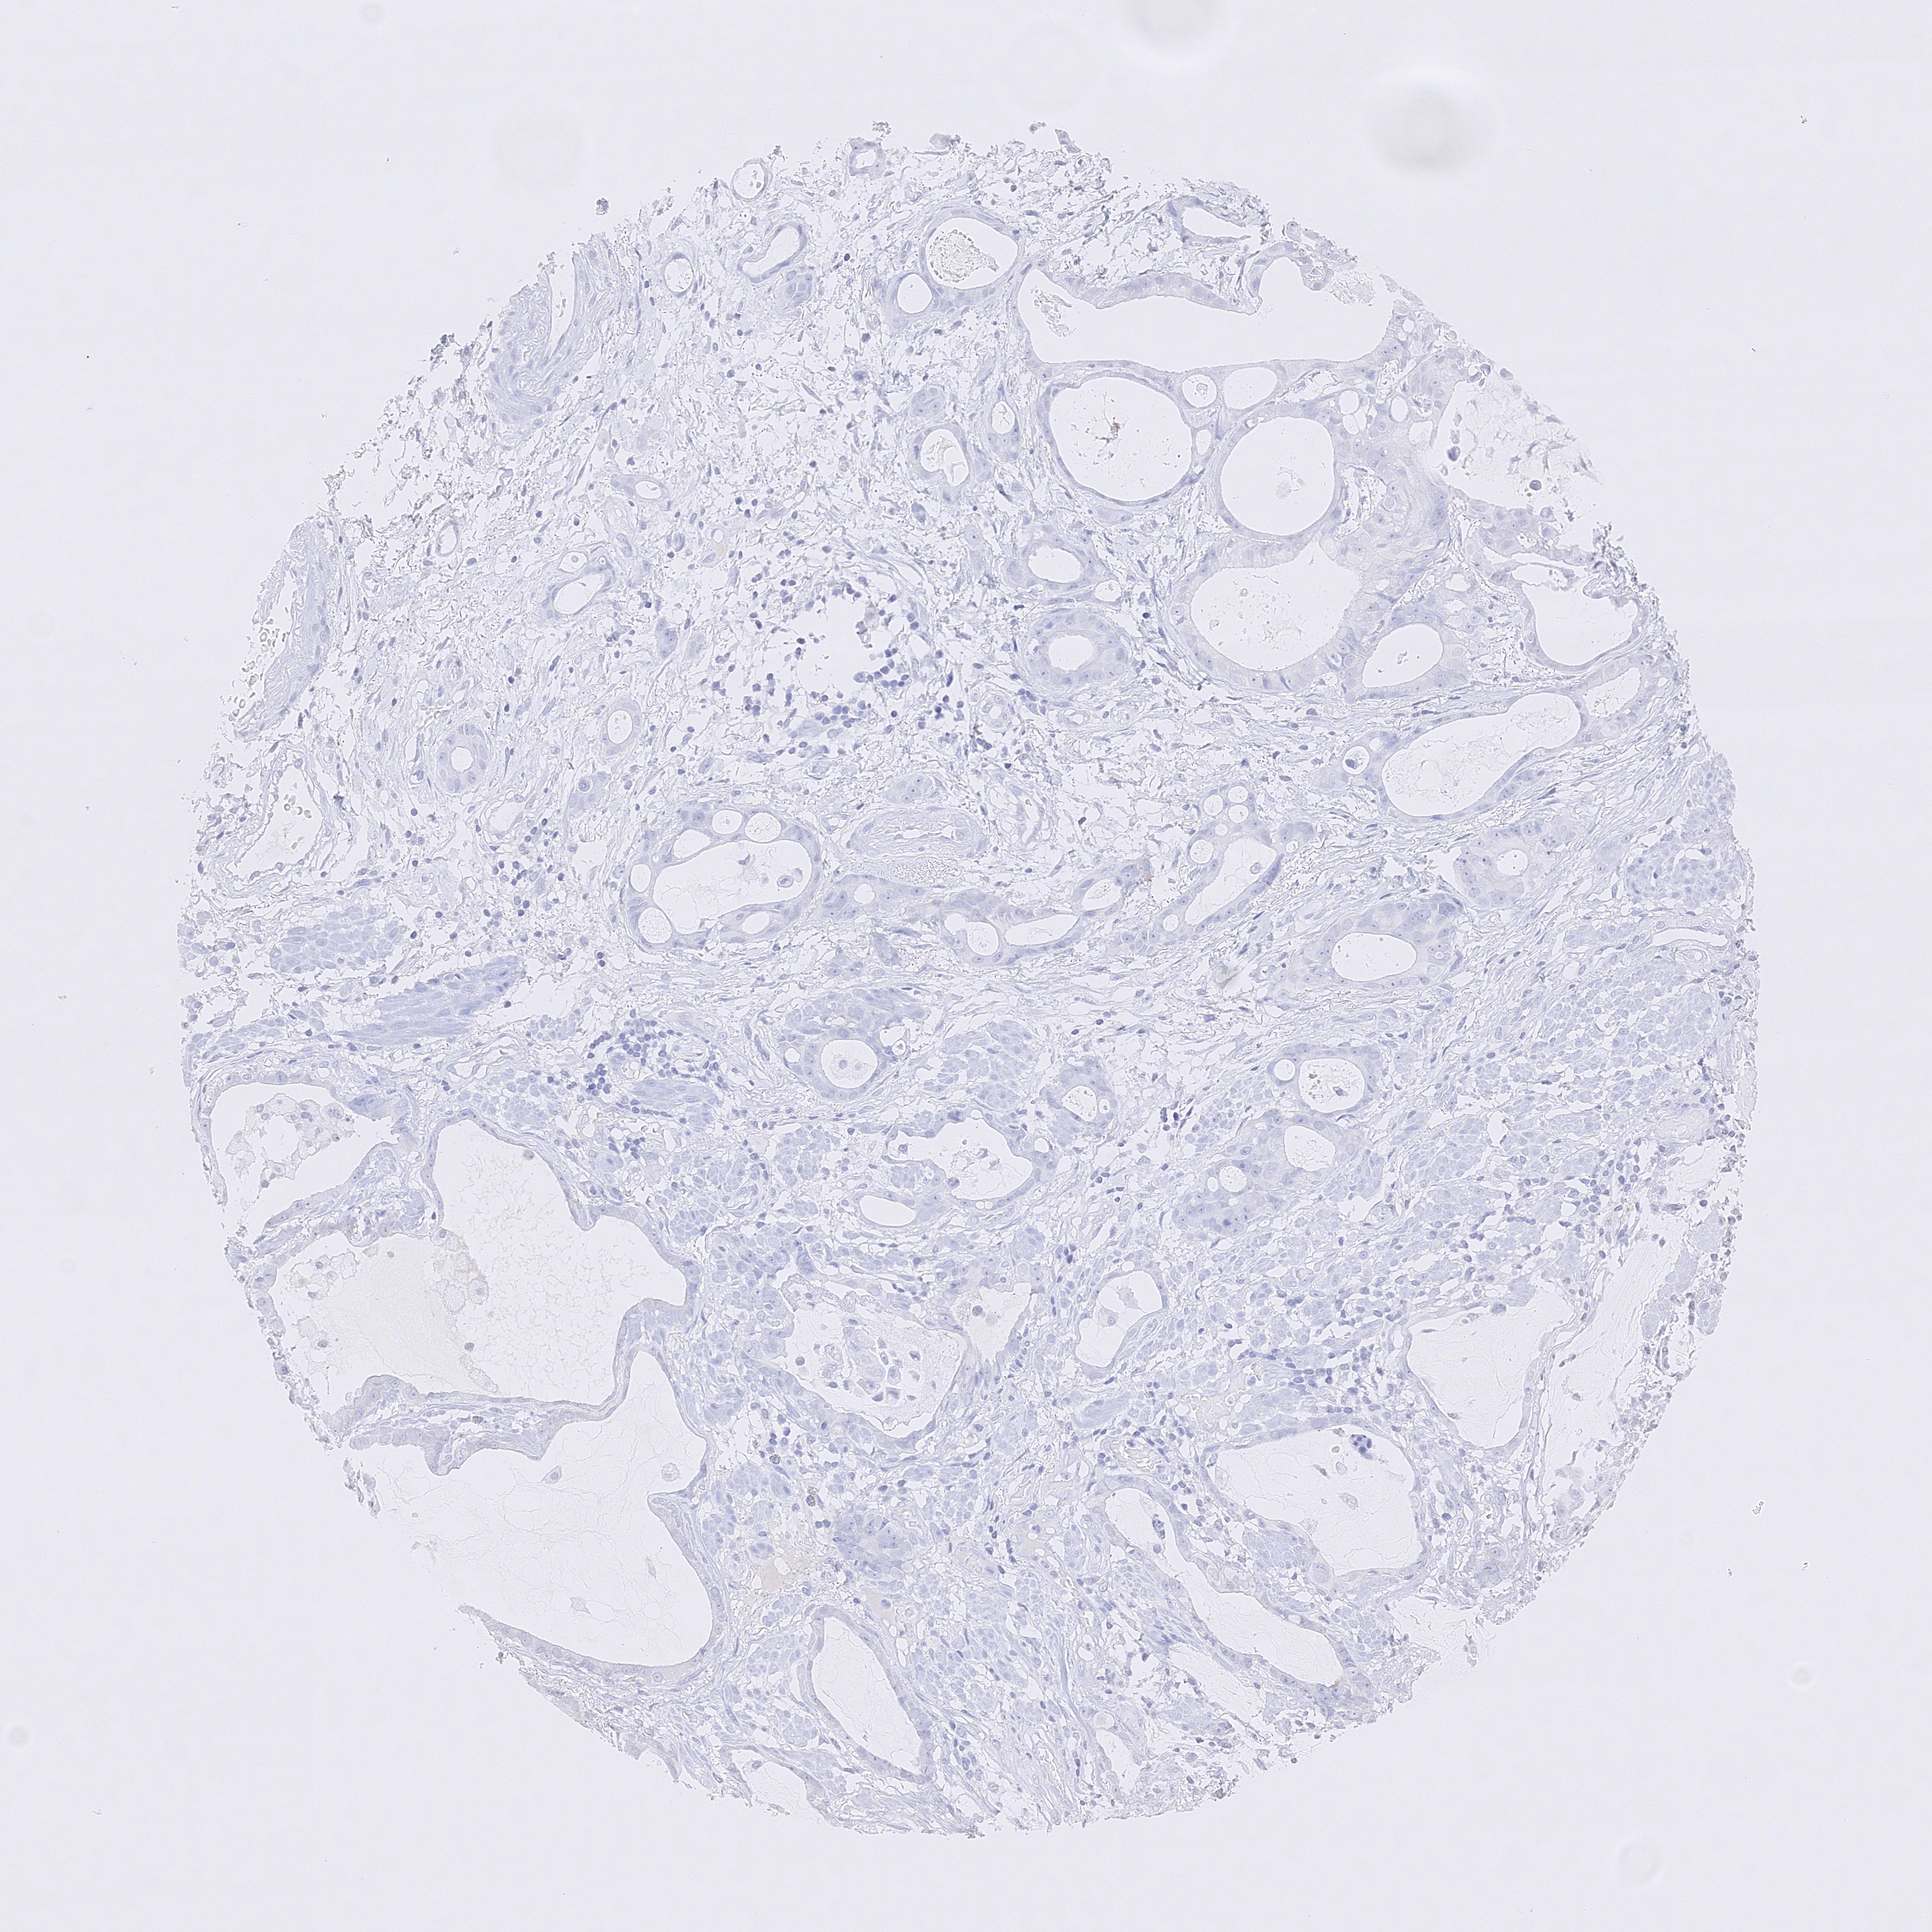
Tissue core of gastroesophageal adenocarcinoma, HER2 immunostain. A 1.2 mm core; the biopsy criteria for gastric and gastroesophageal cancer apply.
{"her2_score": "0", "interpretation": "negative"}